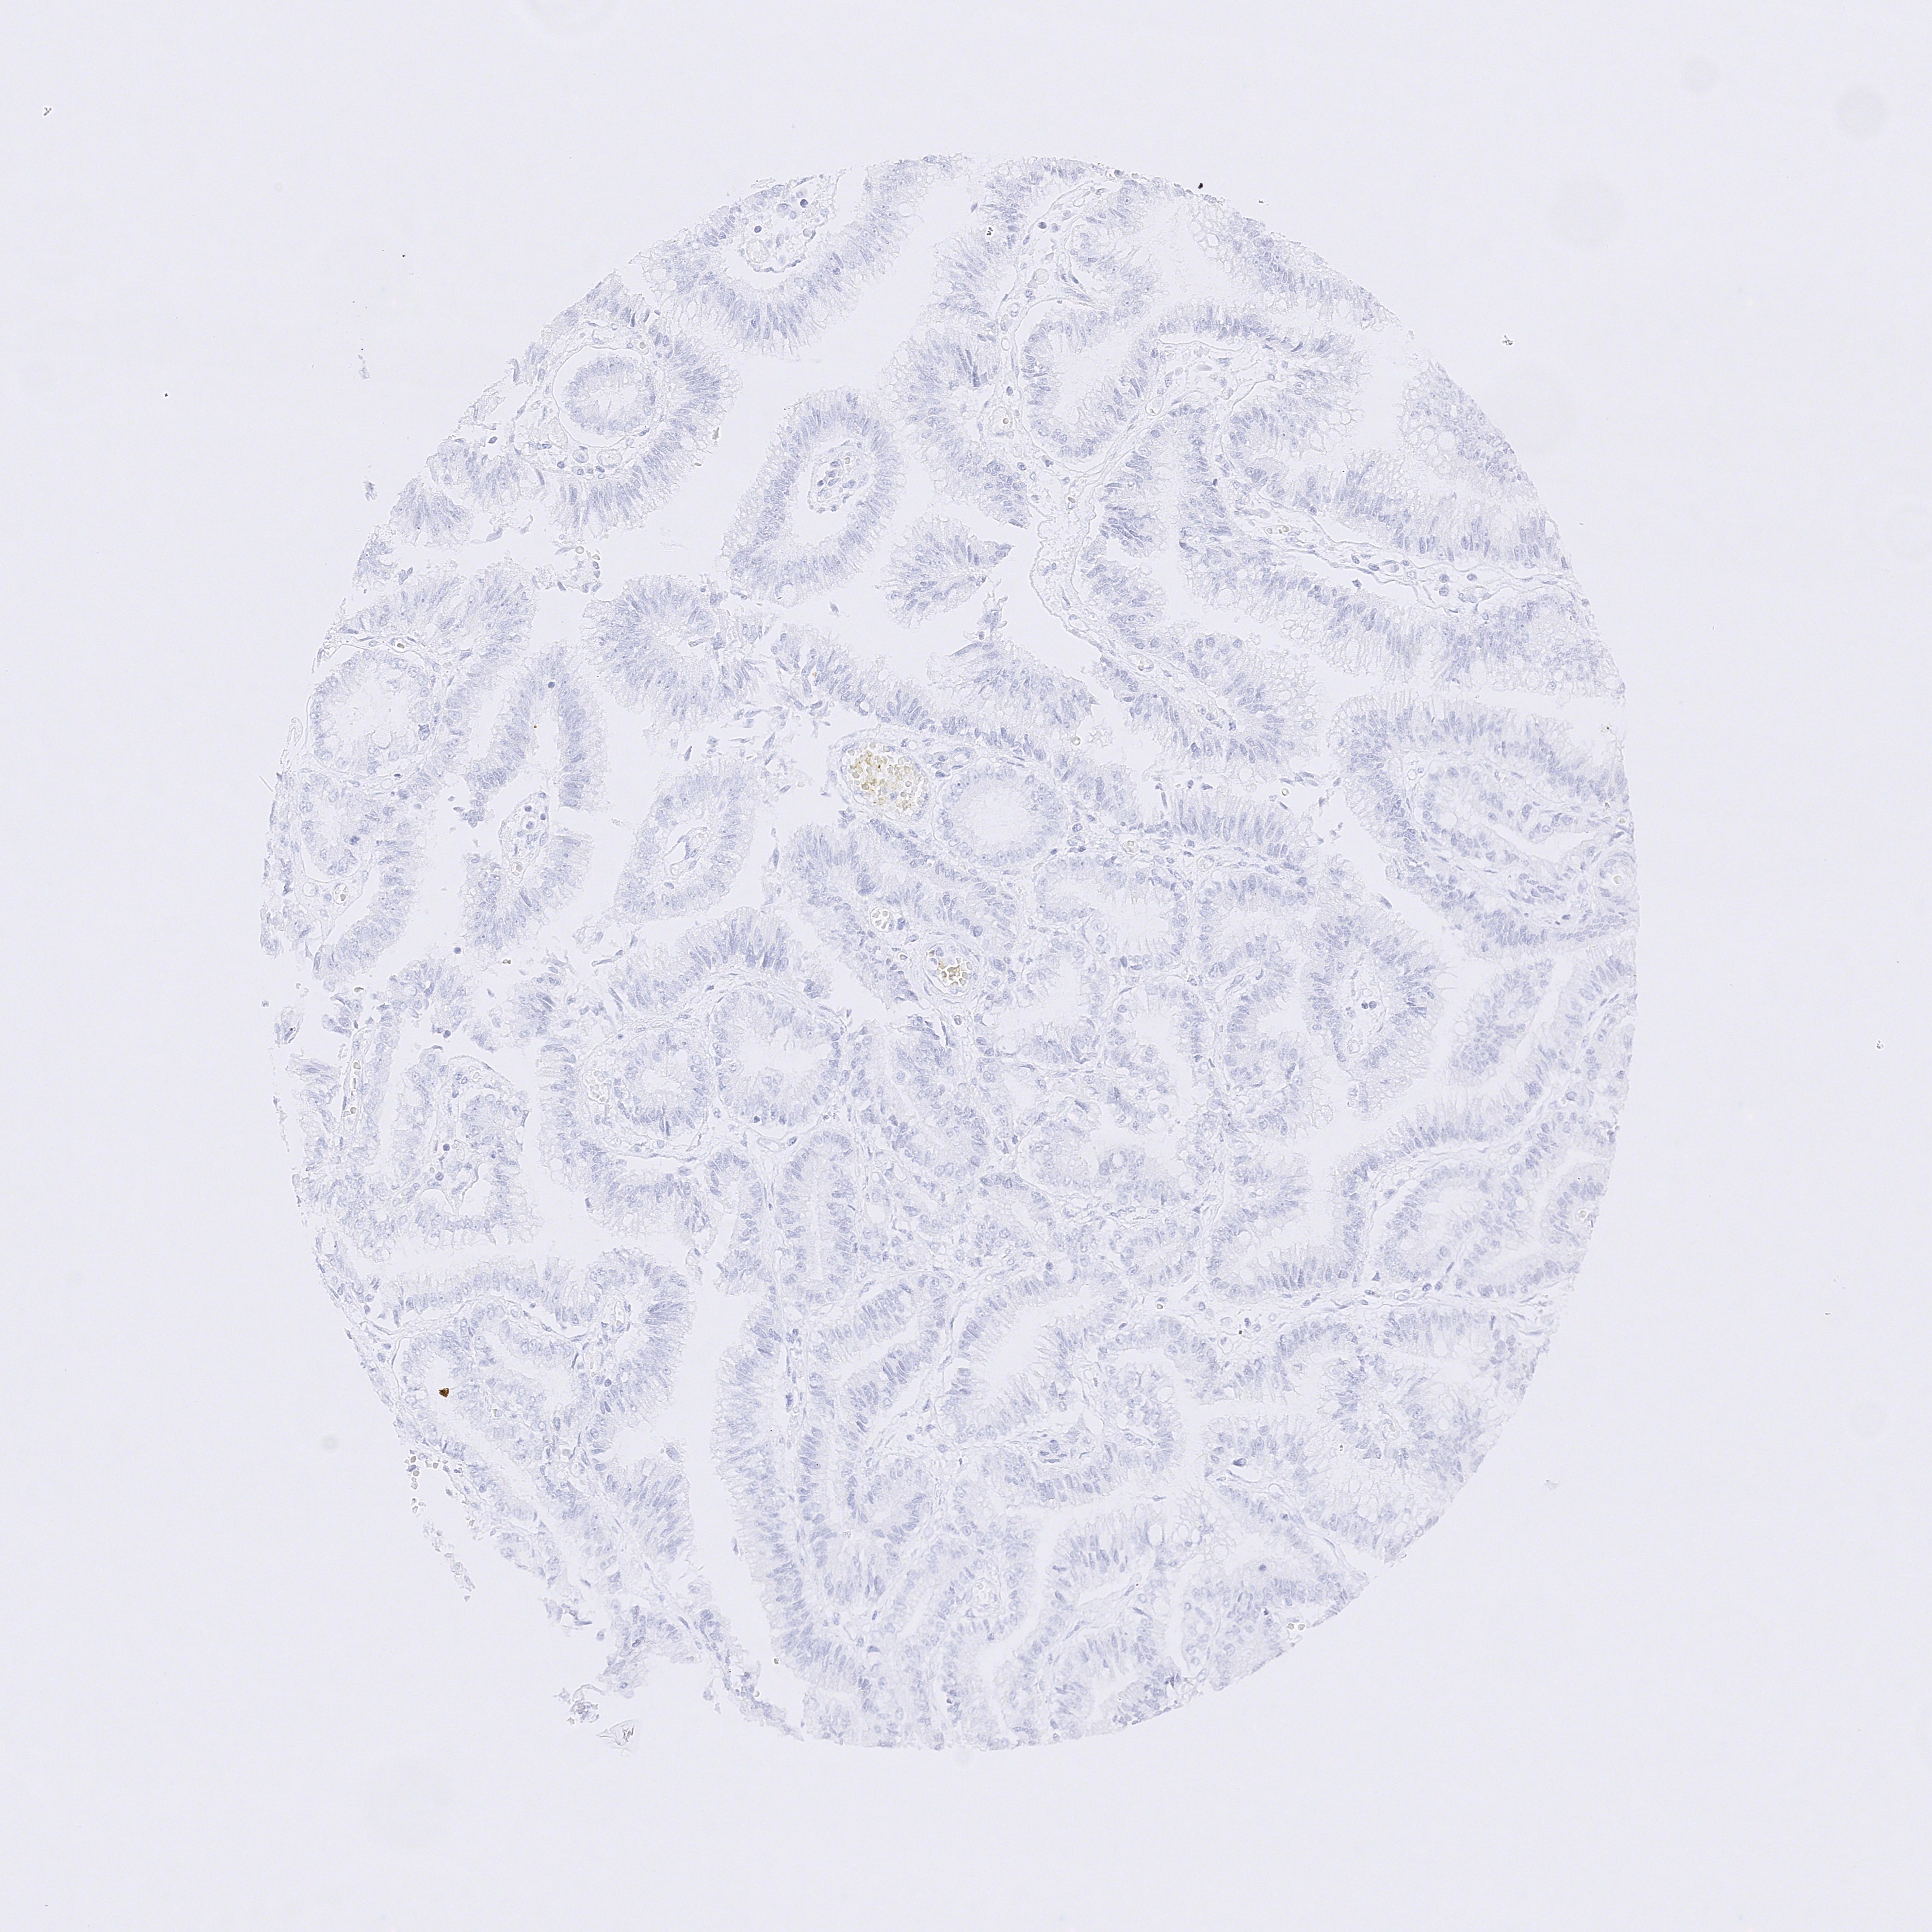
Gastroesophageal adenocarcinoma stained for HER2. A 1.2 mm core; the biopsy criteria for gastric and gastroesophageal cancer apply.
HER2 IHC score: 0
Interpretation: negative